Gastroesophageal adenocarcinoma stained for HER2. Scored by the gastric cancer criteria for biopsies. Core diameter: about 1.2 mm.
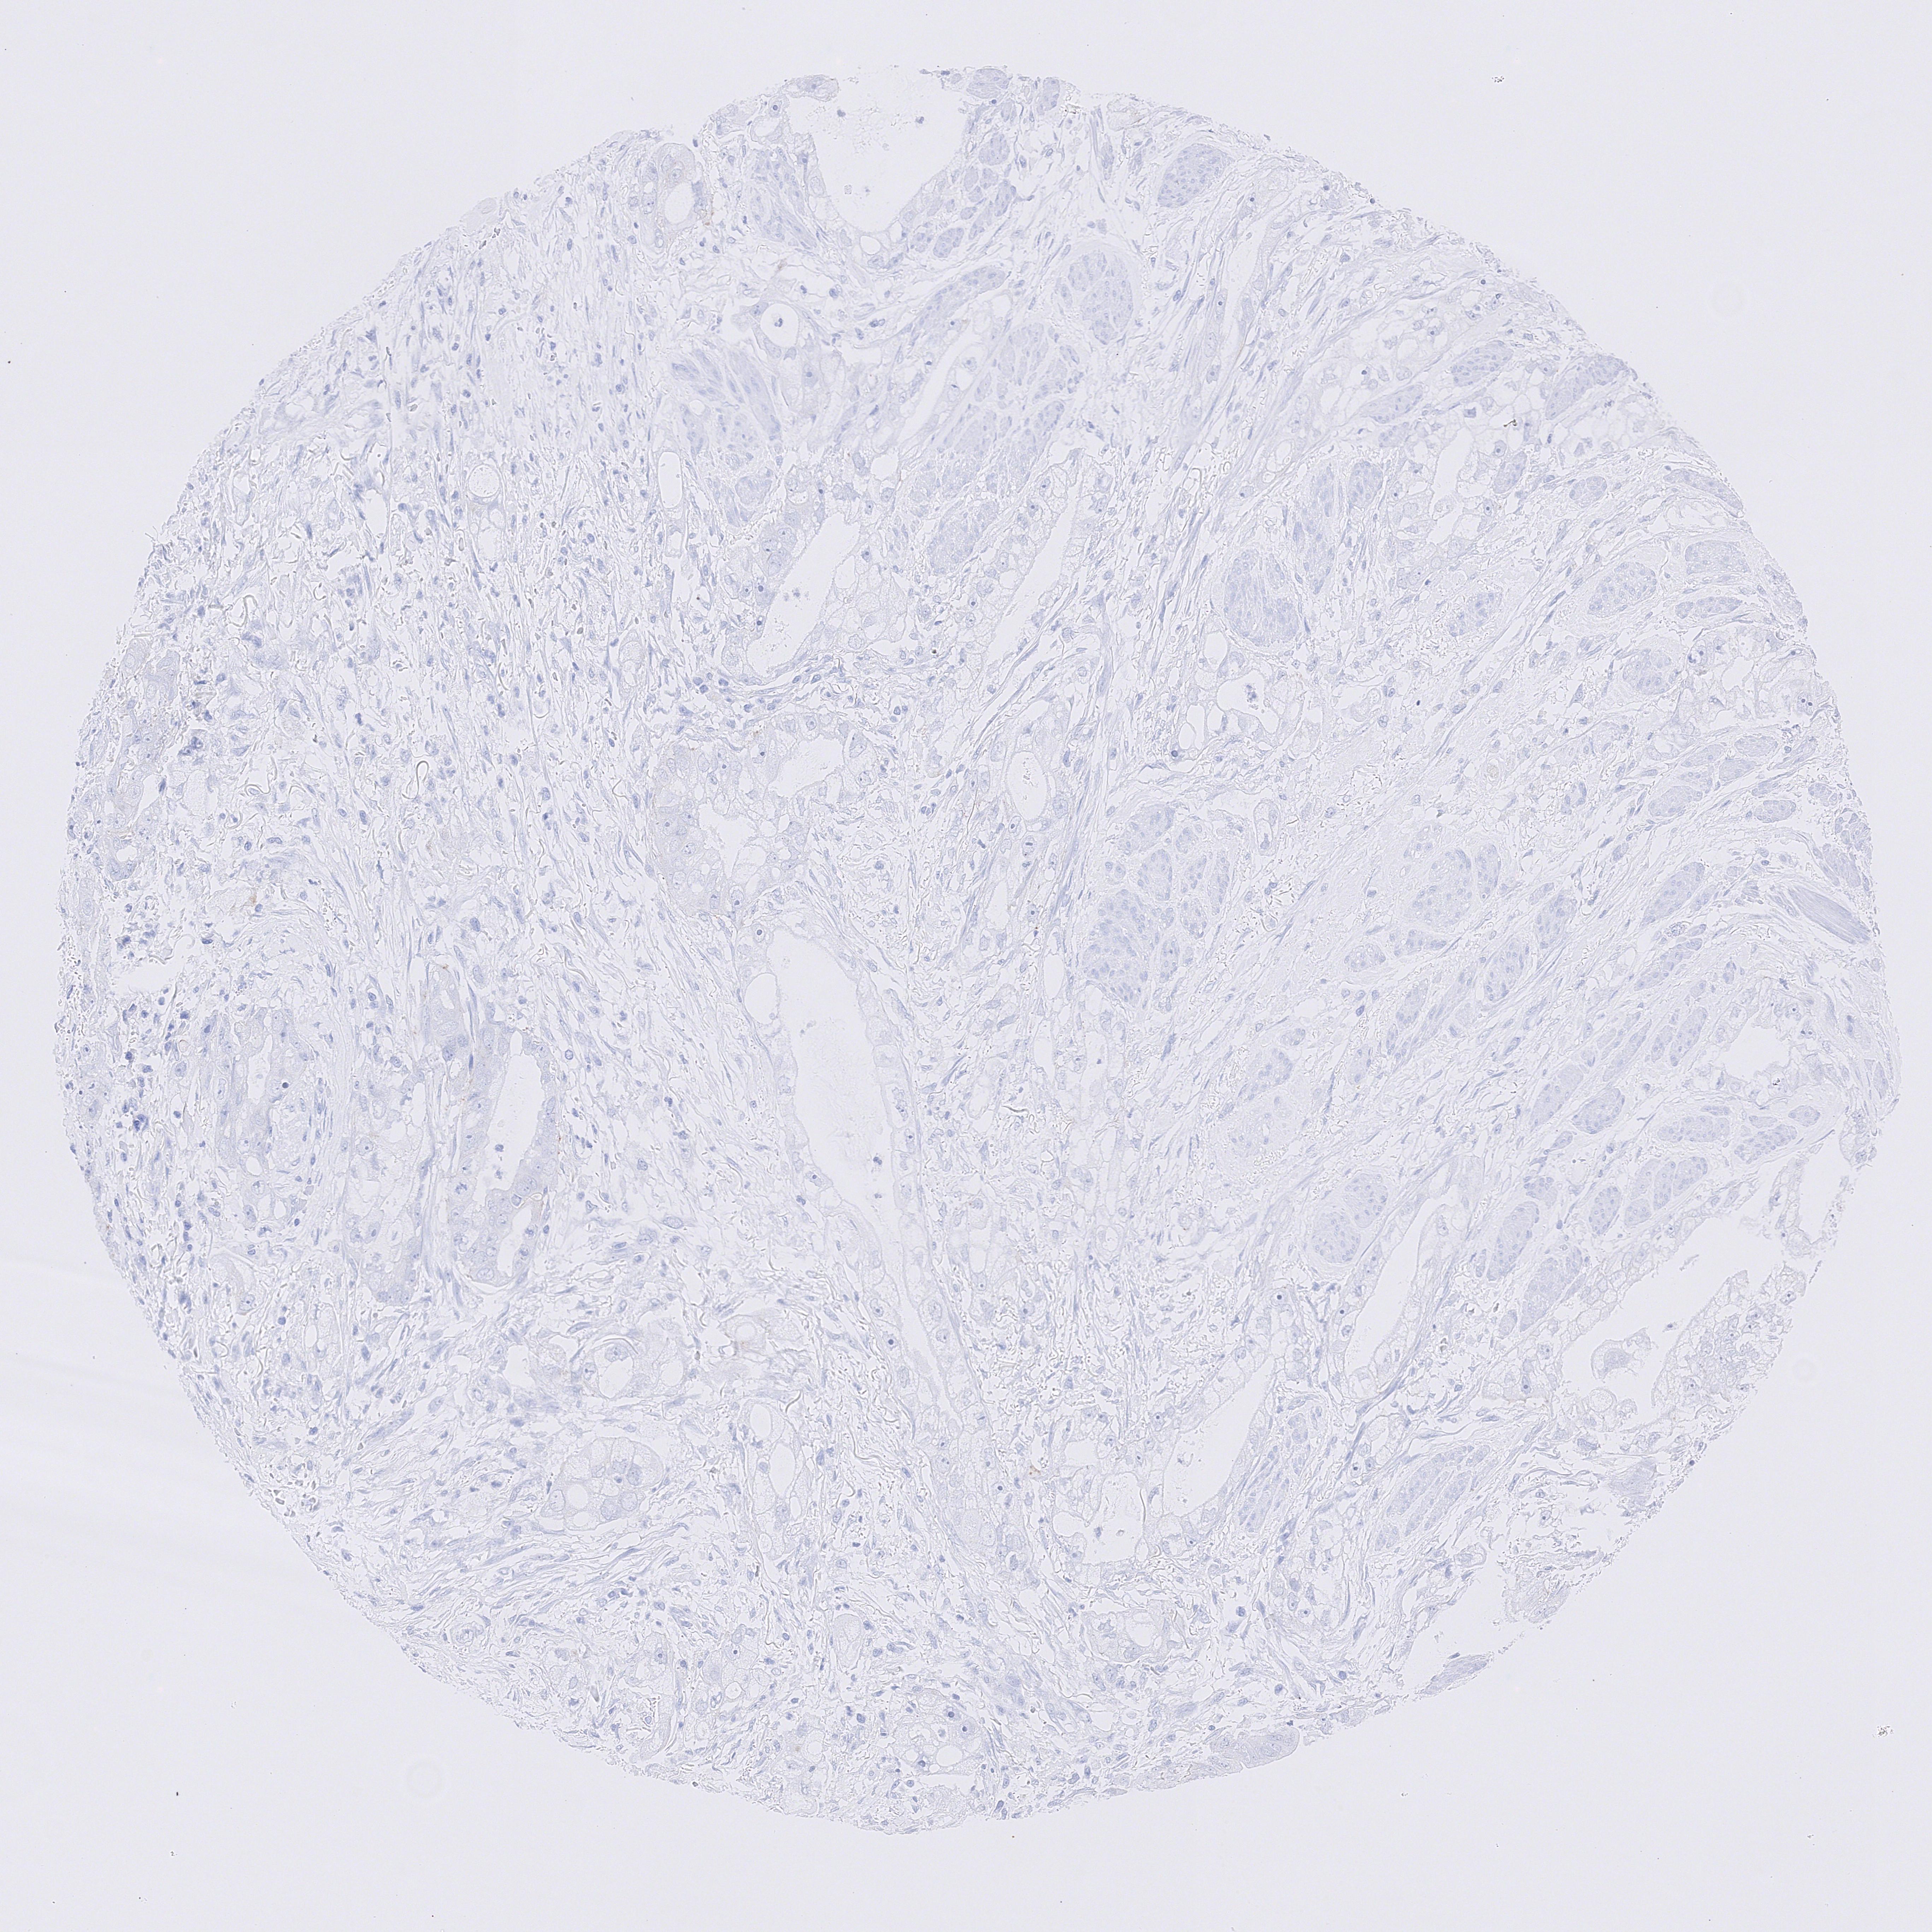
IHC score 0, negative.